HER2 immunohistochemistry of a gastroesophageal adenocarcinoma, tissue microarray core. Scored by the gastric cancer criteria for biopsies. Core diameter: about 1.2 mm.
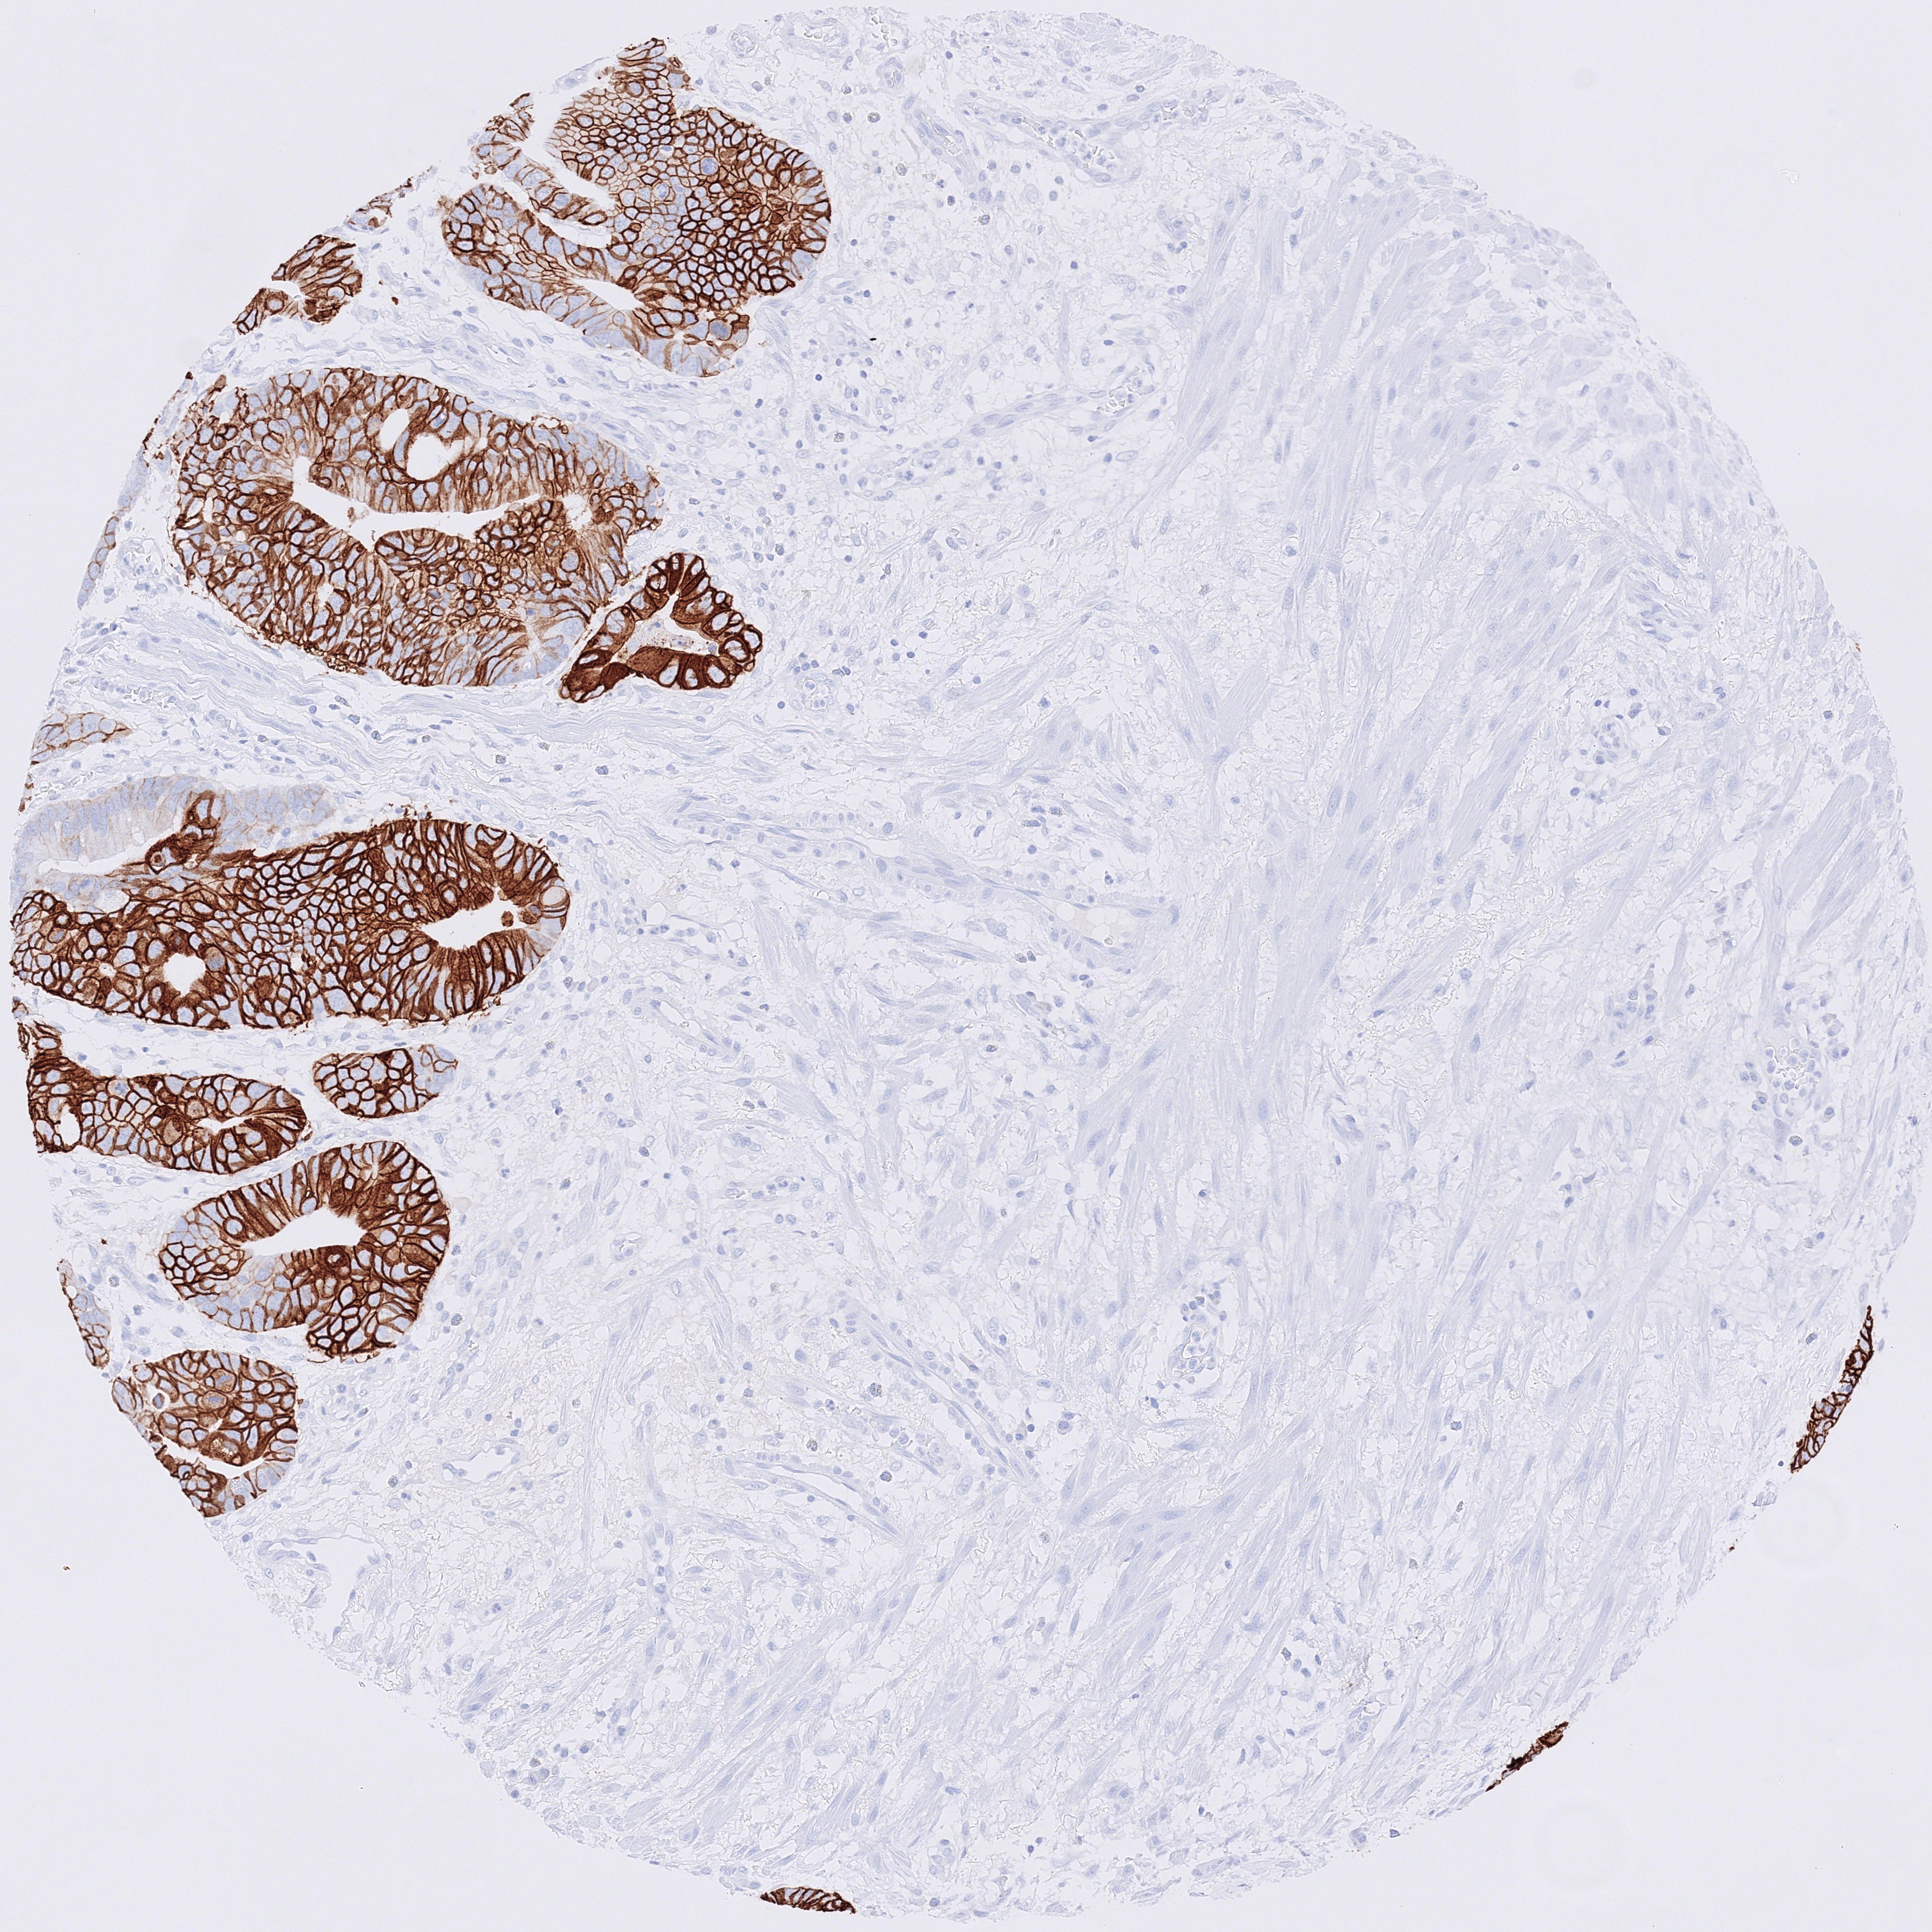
HER2 IHC score 3+, defined as strong complete, basolateral or lateral membrane staining in a group of at least 5 tumor cells. The result is positive.